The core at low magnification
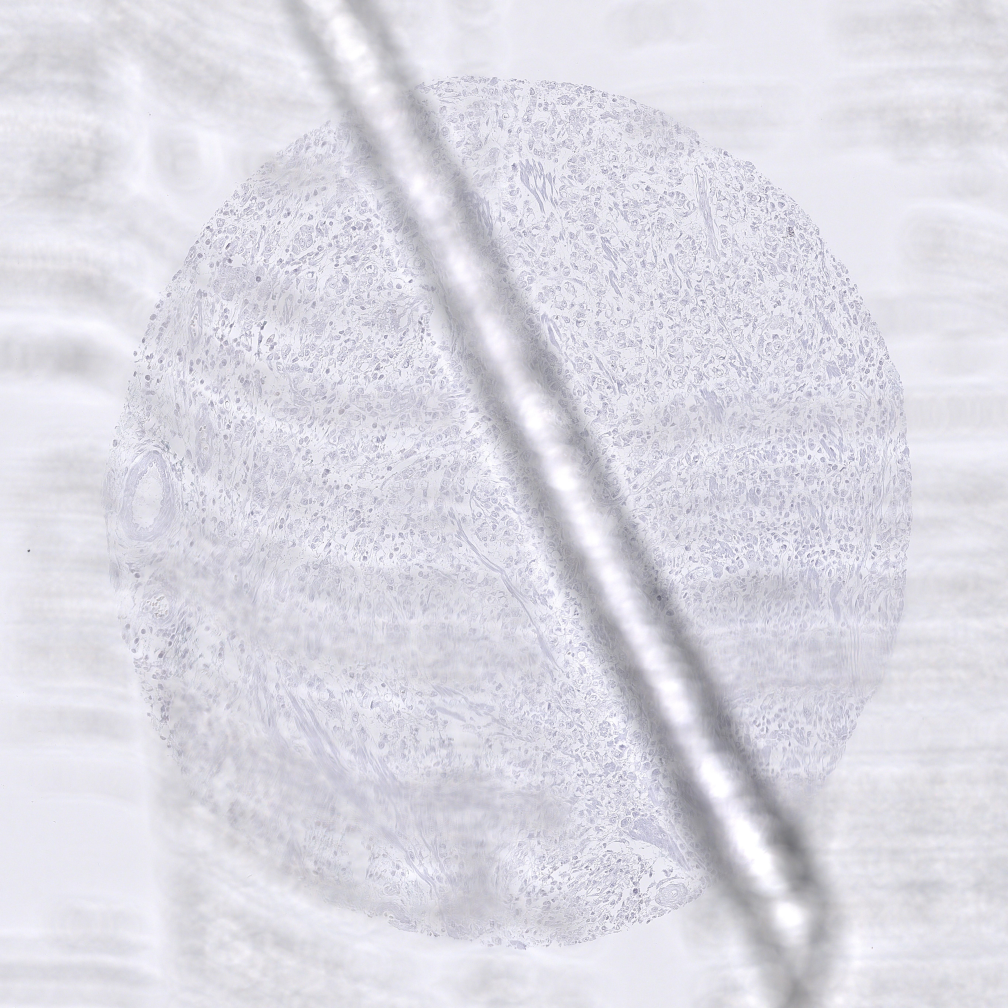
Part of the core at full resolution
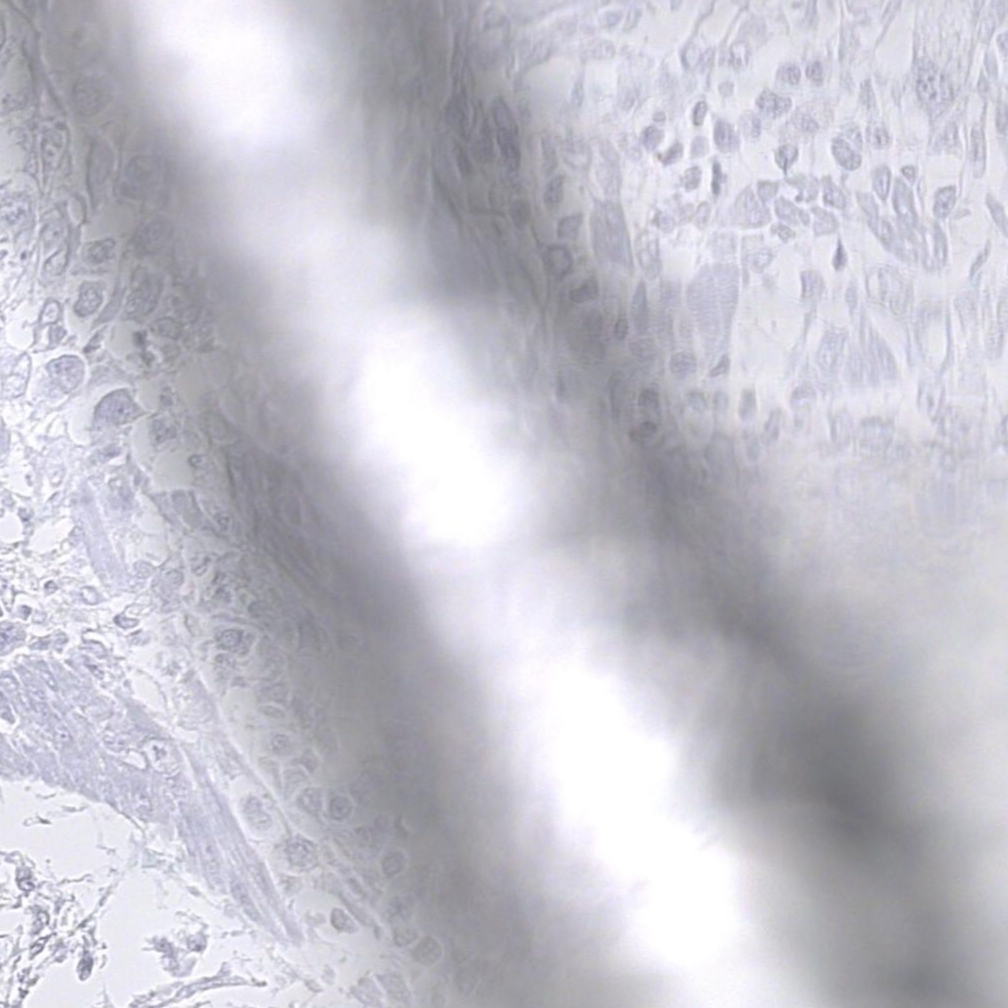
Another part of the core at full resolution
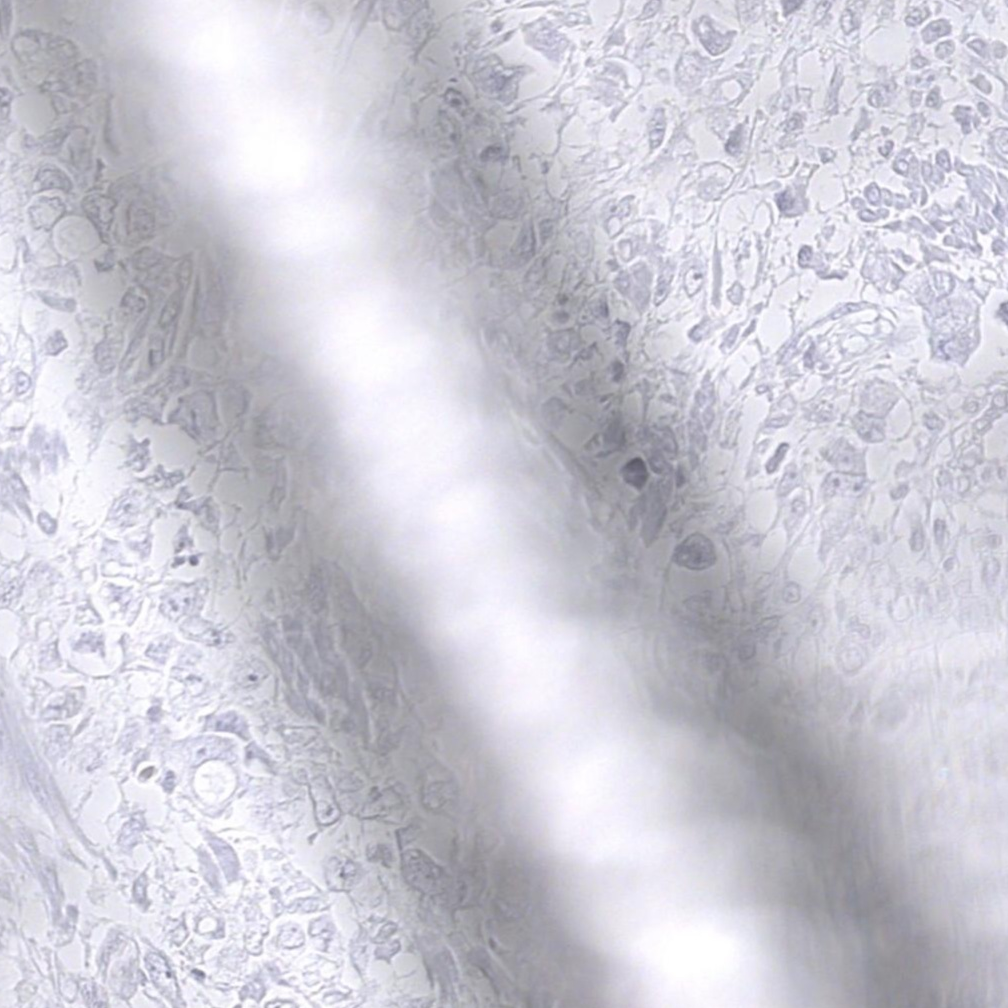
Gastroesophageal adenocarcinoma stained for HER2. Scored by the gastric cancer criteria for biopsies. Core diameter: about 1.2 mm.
IHC score: 0
Interpretation: negative